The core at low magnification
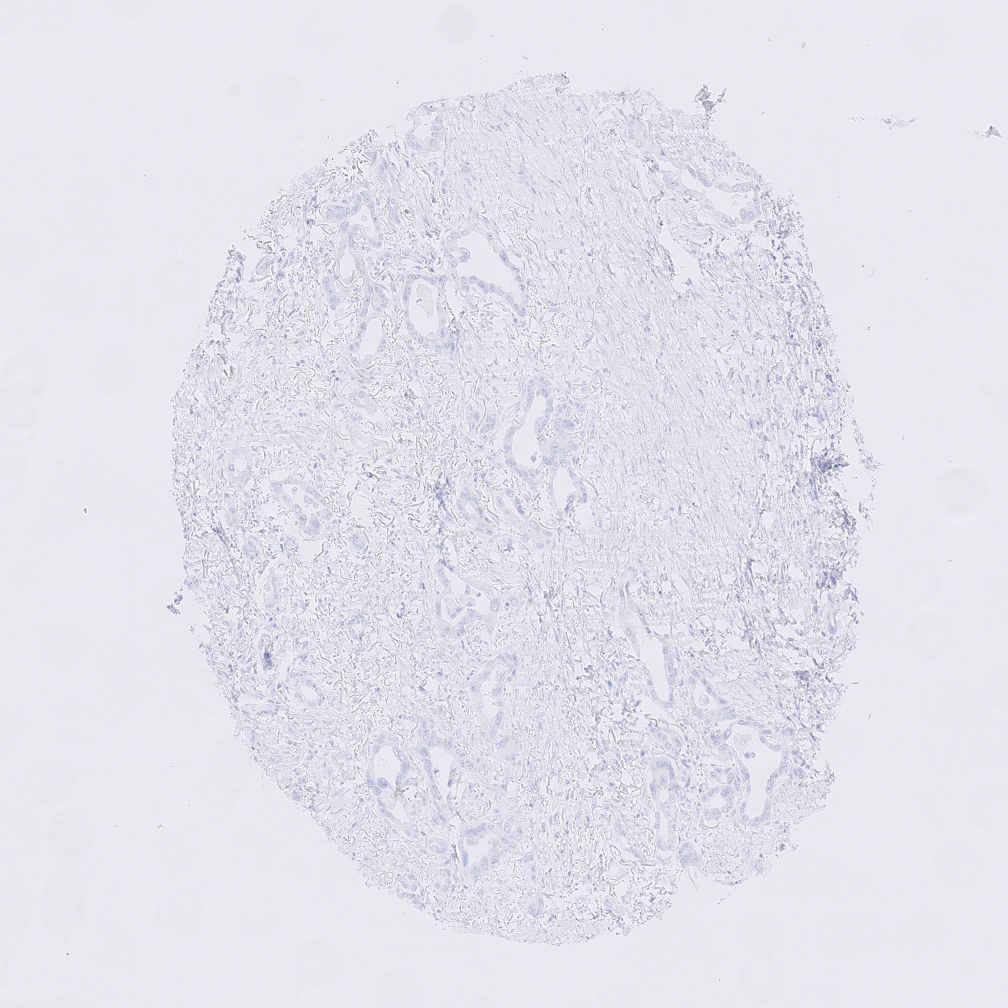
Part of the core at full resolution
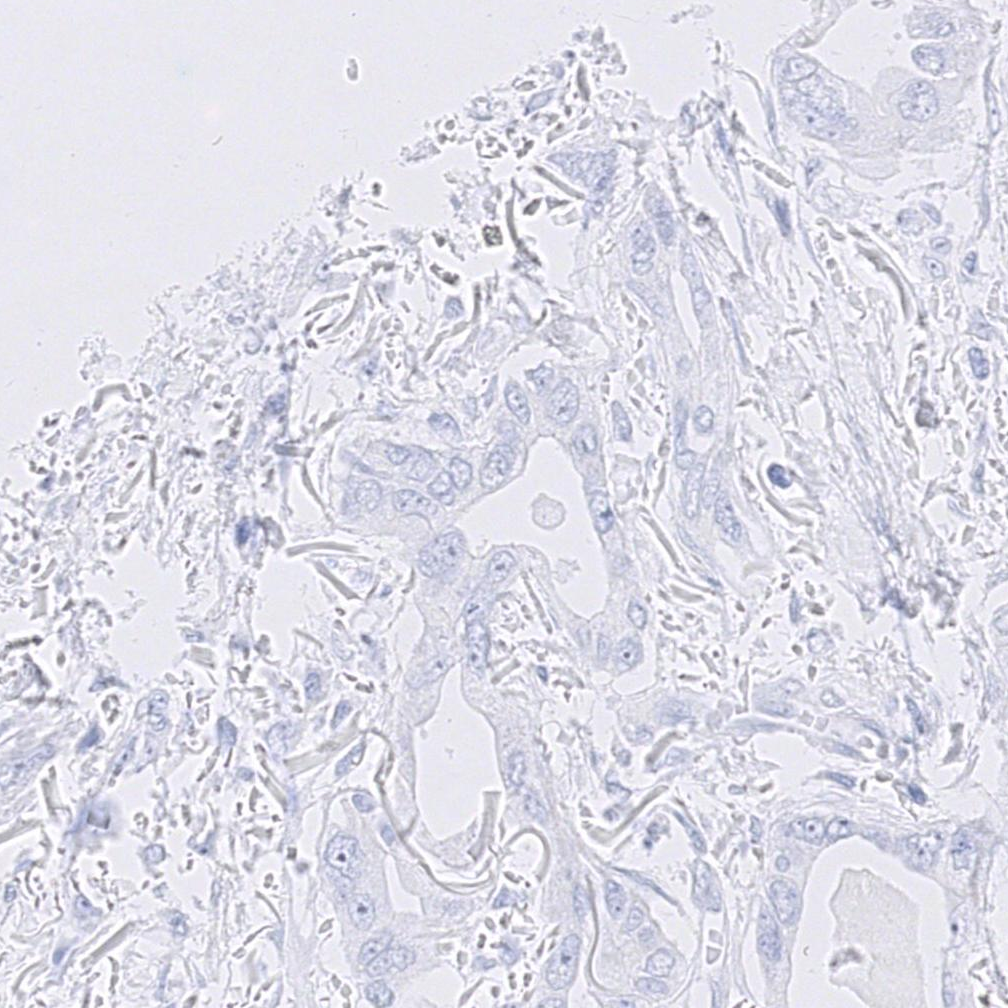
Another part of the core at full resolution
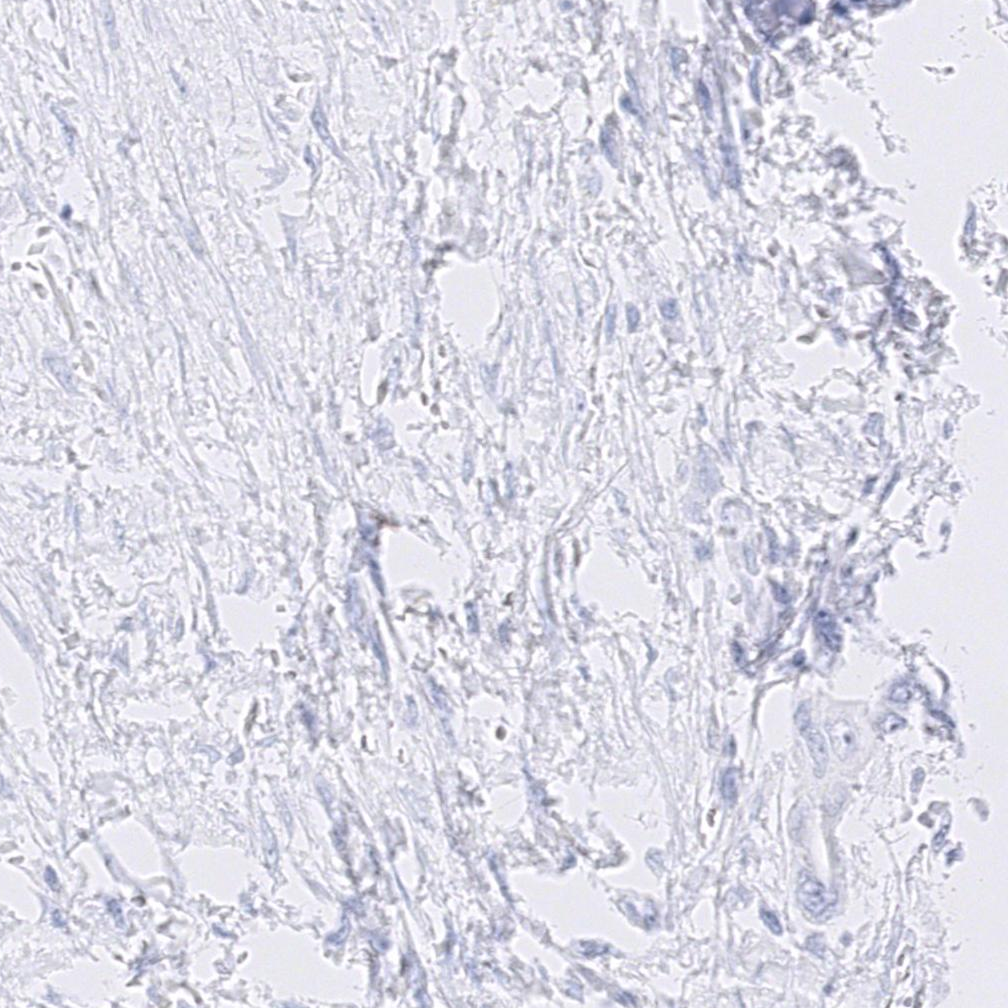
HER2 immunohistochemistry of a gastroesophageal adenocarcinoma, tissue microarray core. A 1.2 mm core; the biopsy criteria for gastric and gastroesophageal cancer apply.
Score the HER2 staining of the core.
Score 0, which is negative.